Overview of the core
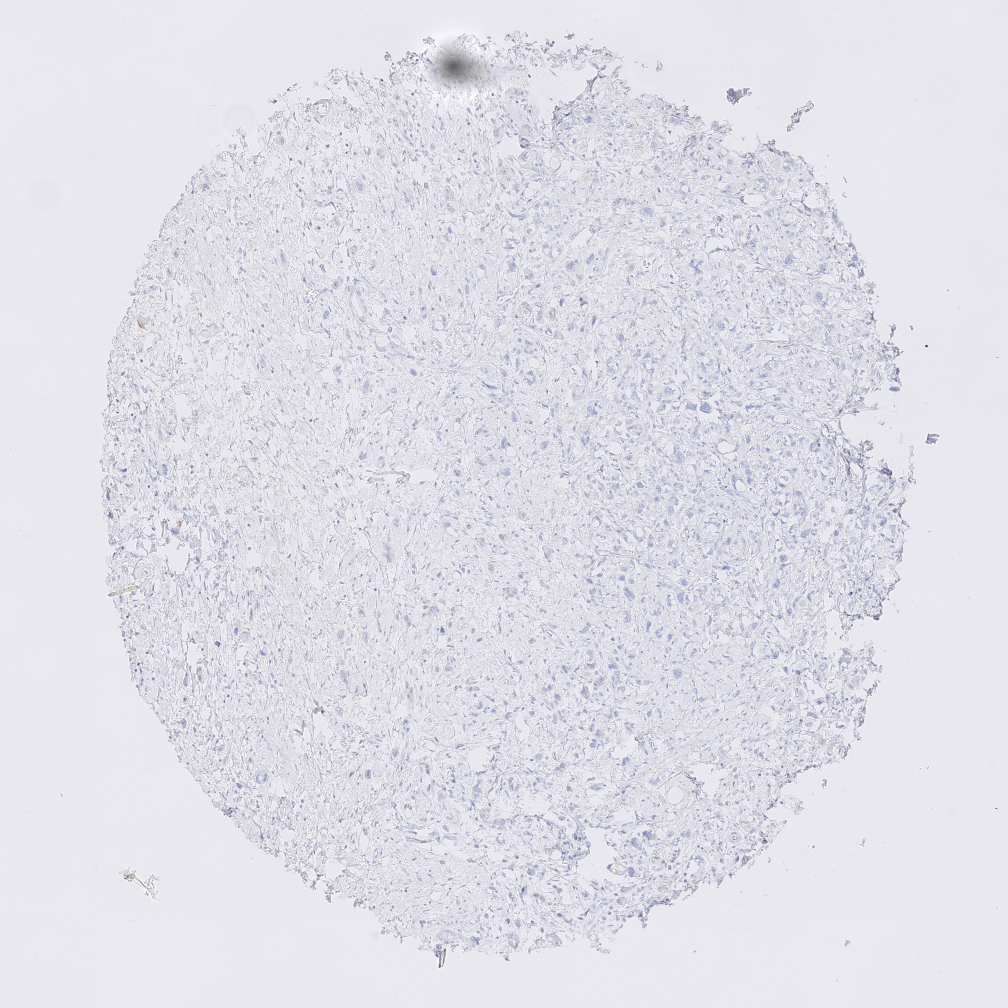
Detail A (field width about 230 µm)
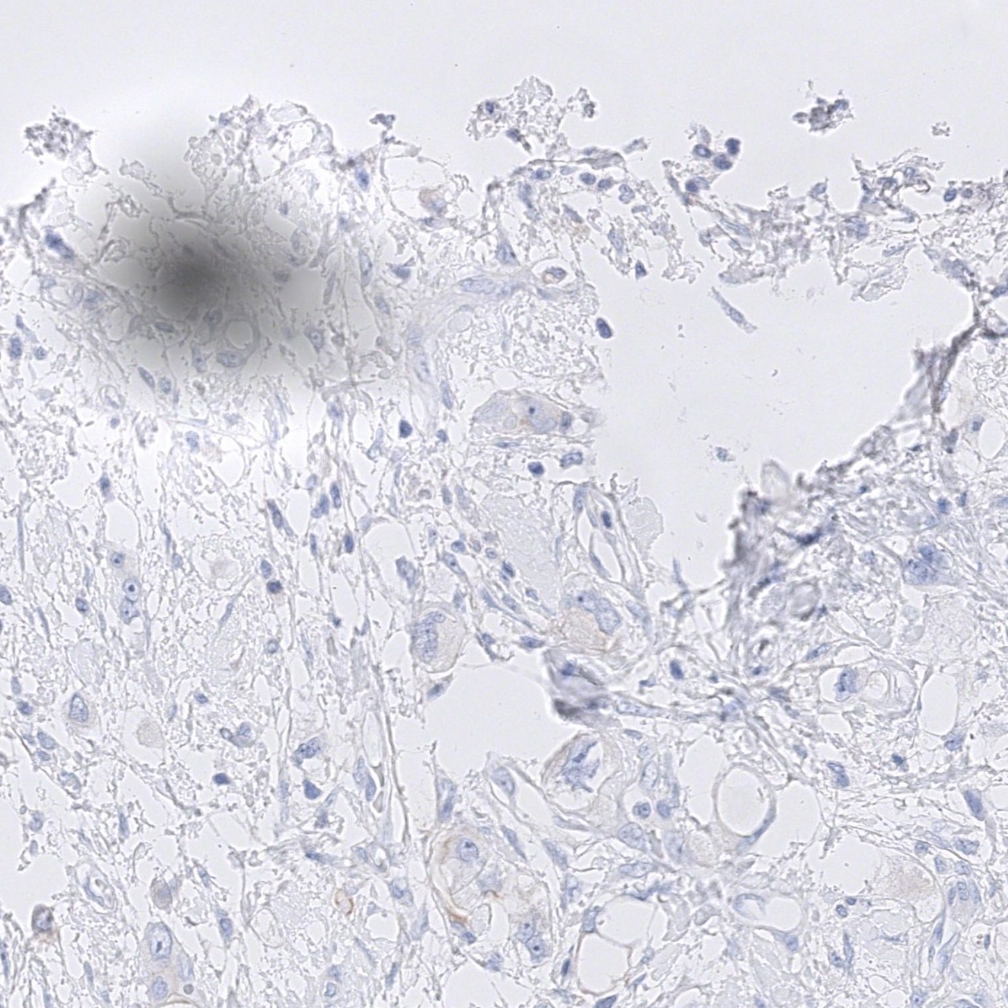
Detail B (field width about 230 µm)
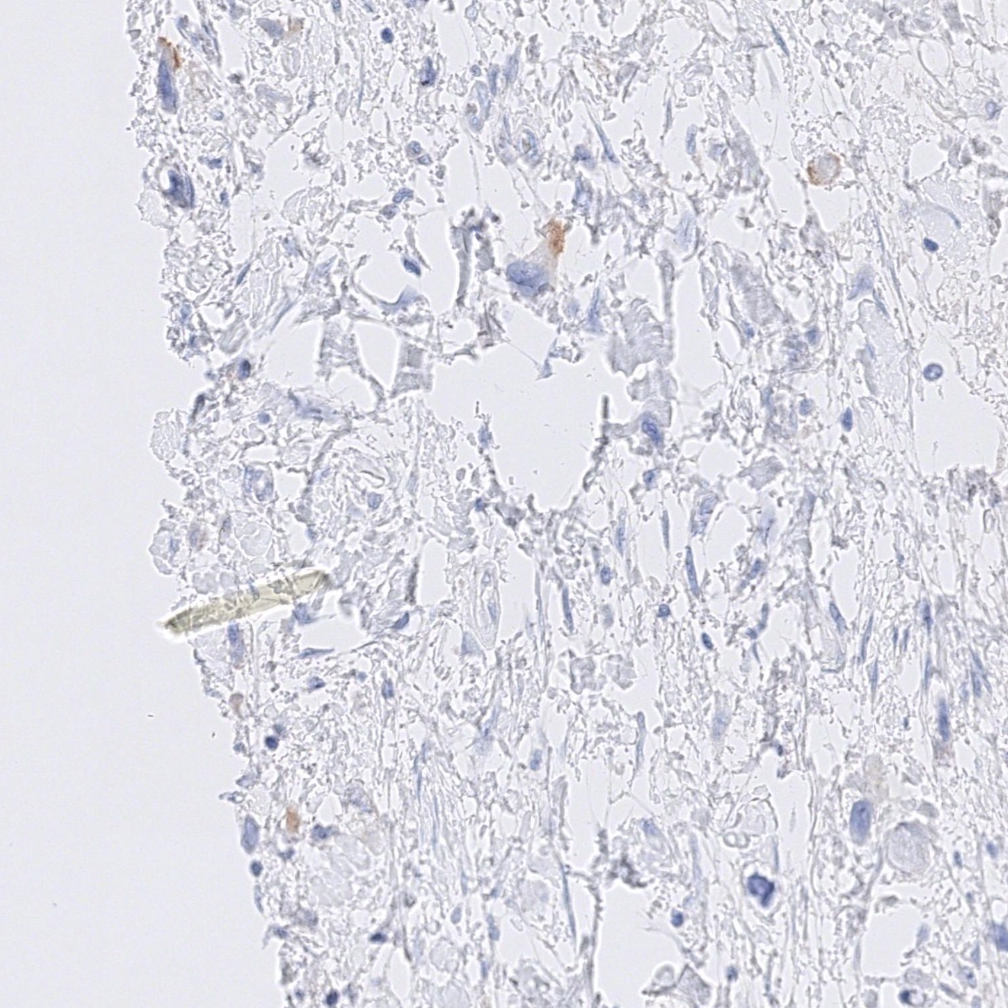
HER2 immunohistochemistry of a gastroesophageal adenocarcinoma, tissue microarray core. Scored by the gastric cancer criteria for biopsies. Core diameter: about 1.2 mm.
The core is HER2-negative.